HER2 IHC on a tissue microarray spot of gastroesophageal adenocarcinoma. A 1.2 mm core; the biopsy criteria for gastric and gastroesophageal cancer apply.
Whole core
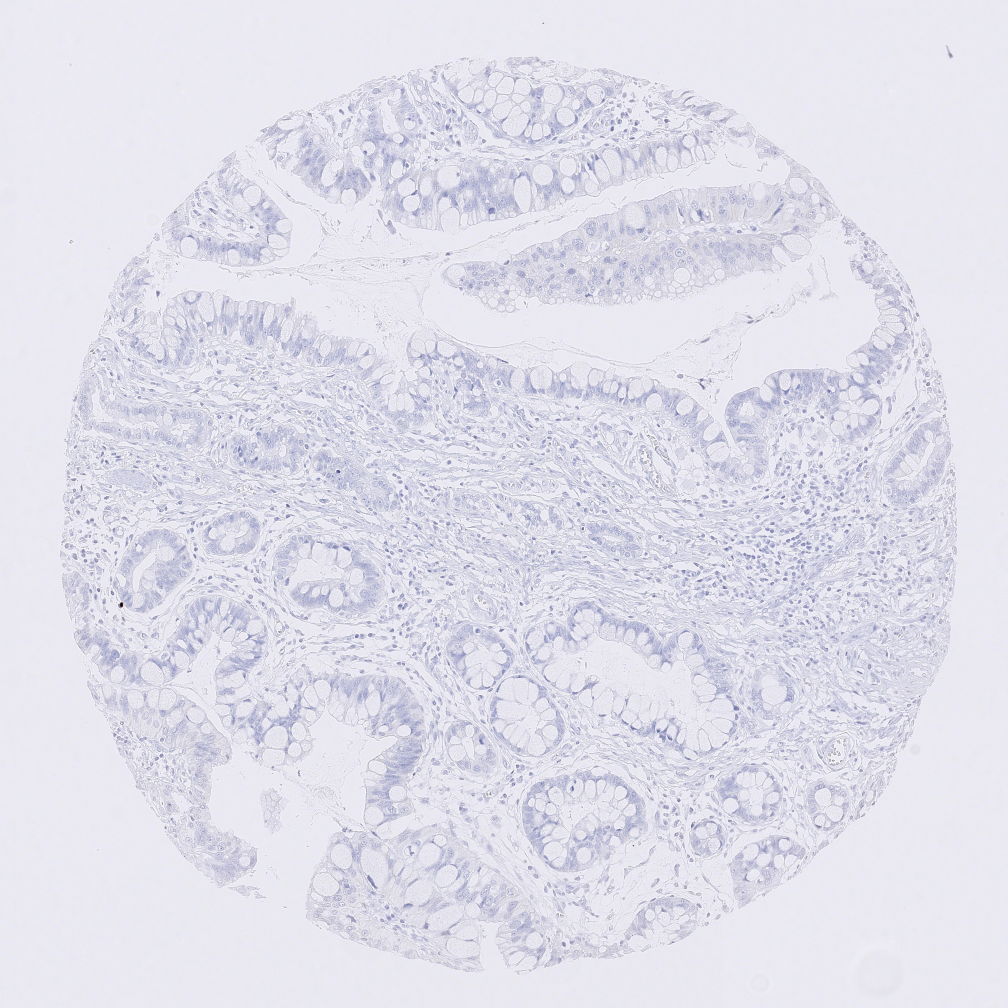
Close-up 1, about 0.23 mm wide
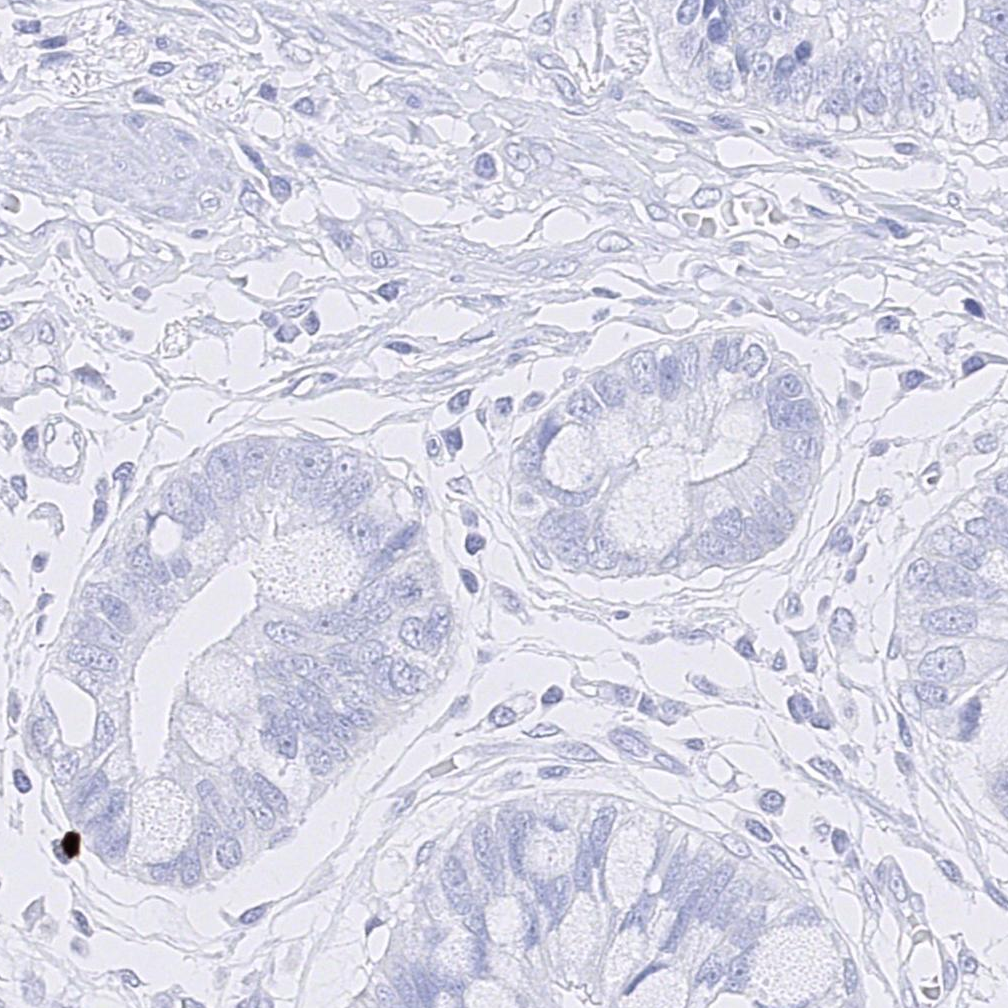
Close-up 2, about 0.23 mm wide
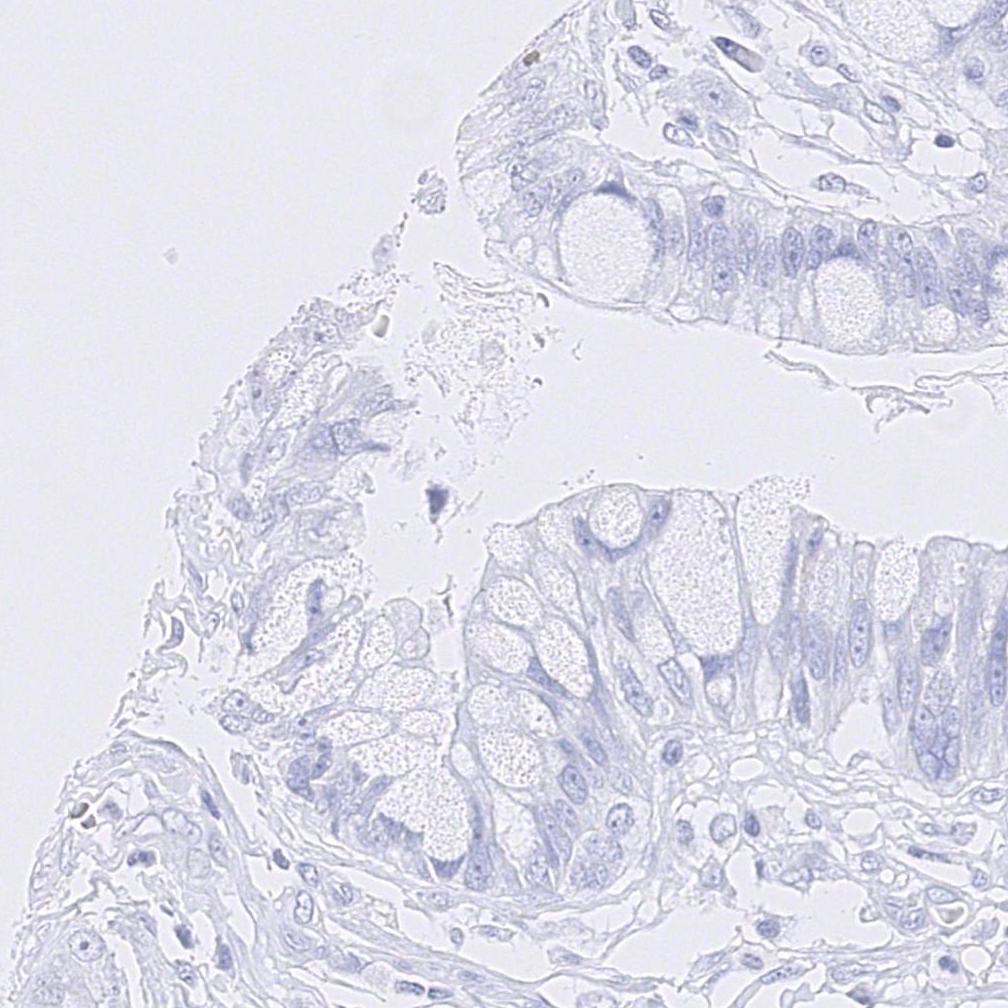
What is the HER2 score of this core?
IHC score: 0, negative. This score means no membrane staining, or staining in fewer than 5 tumor cells.